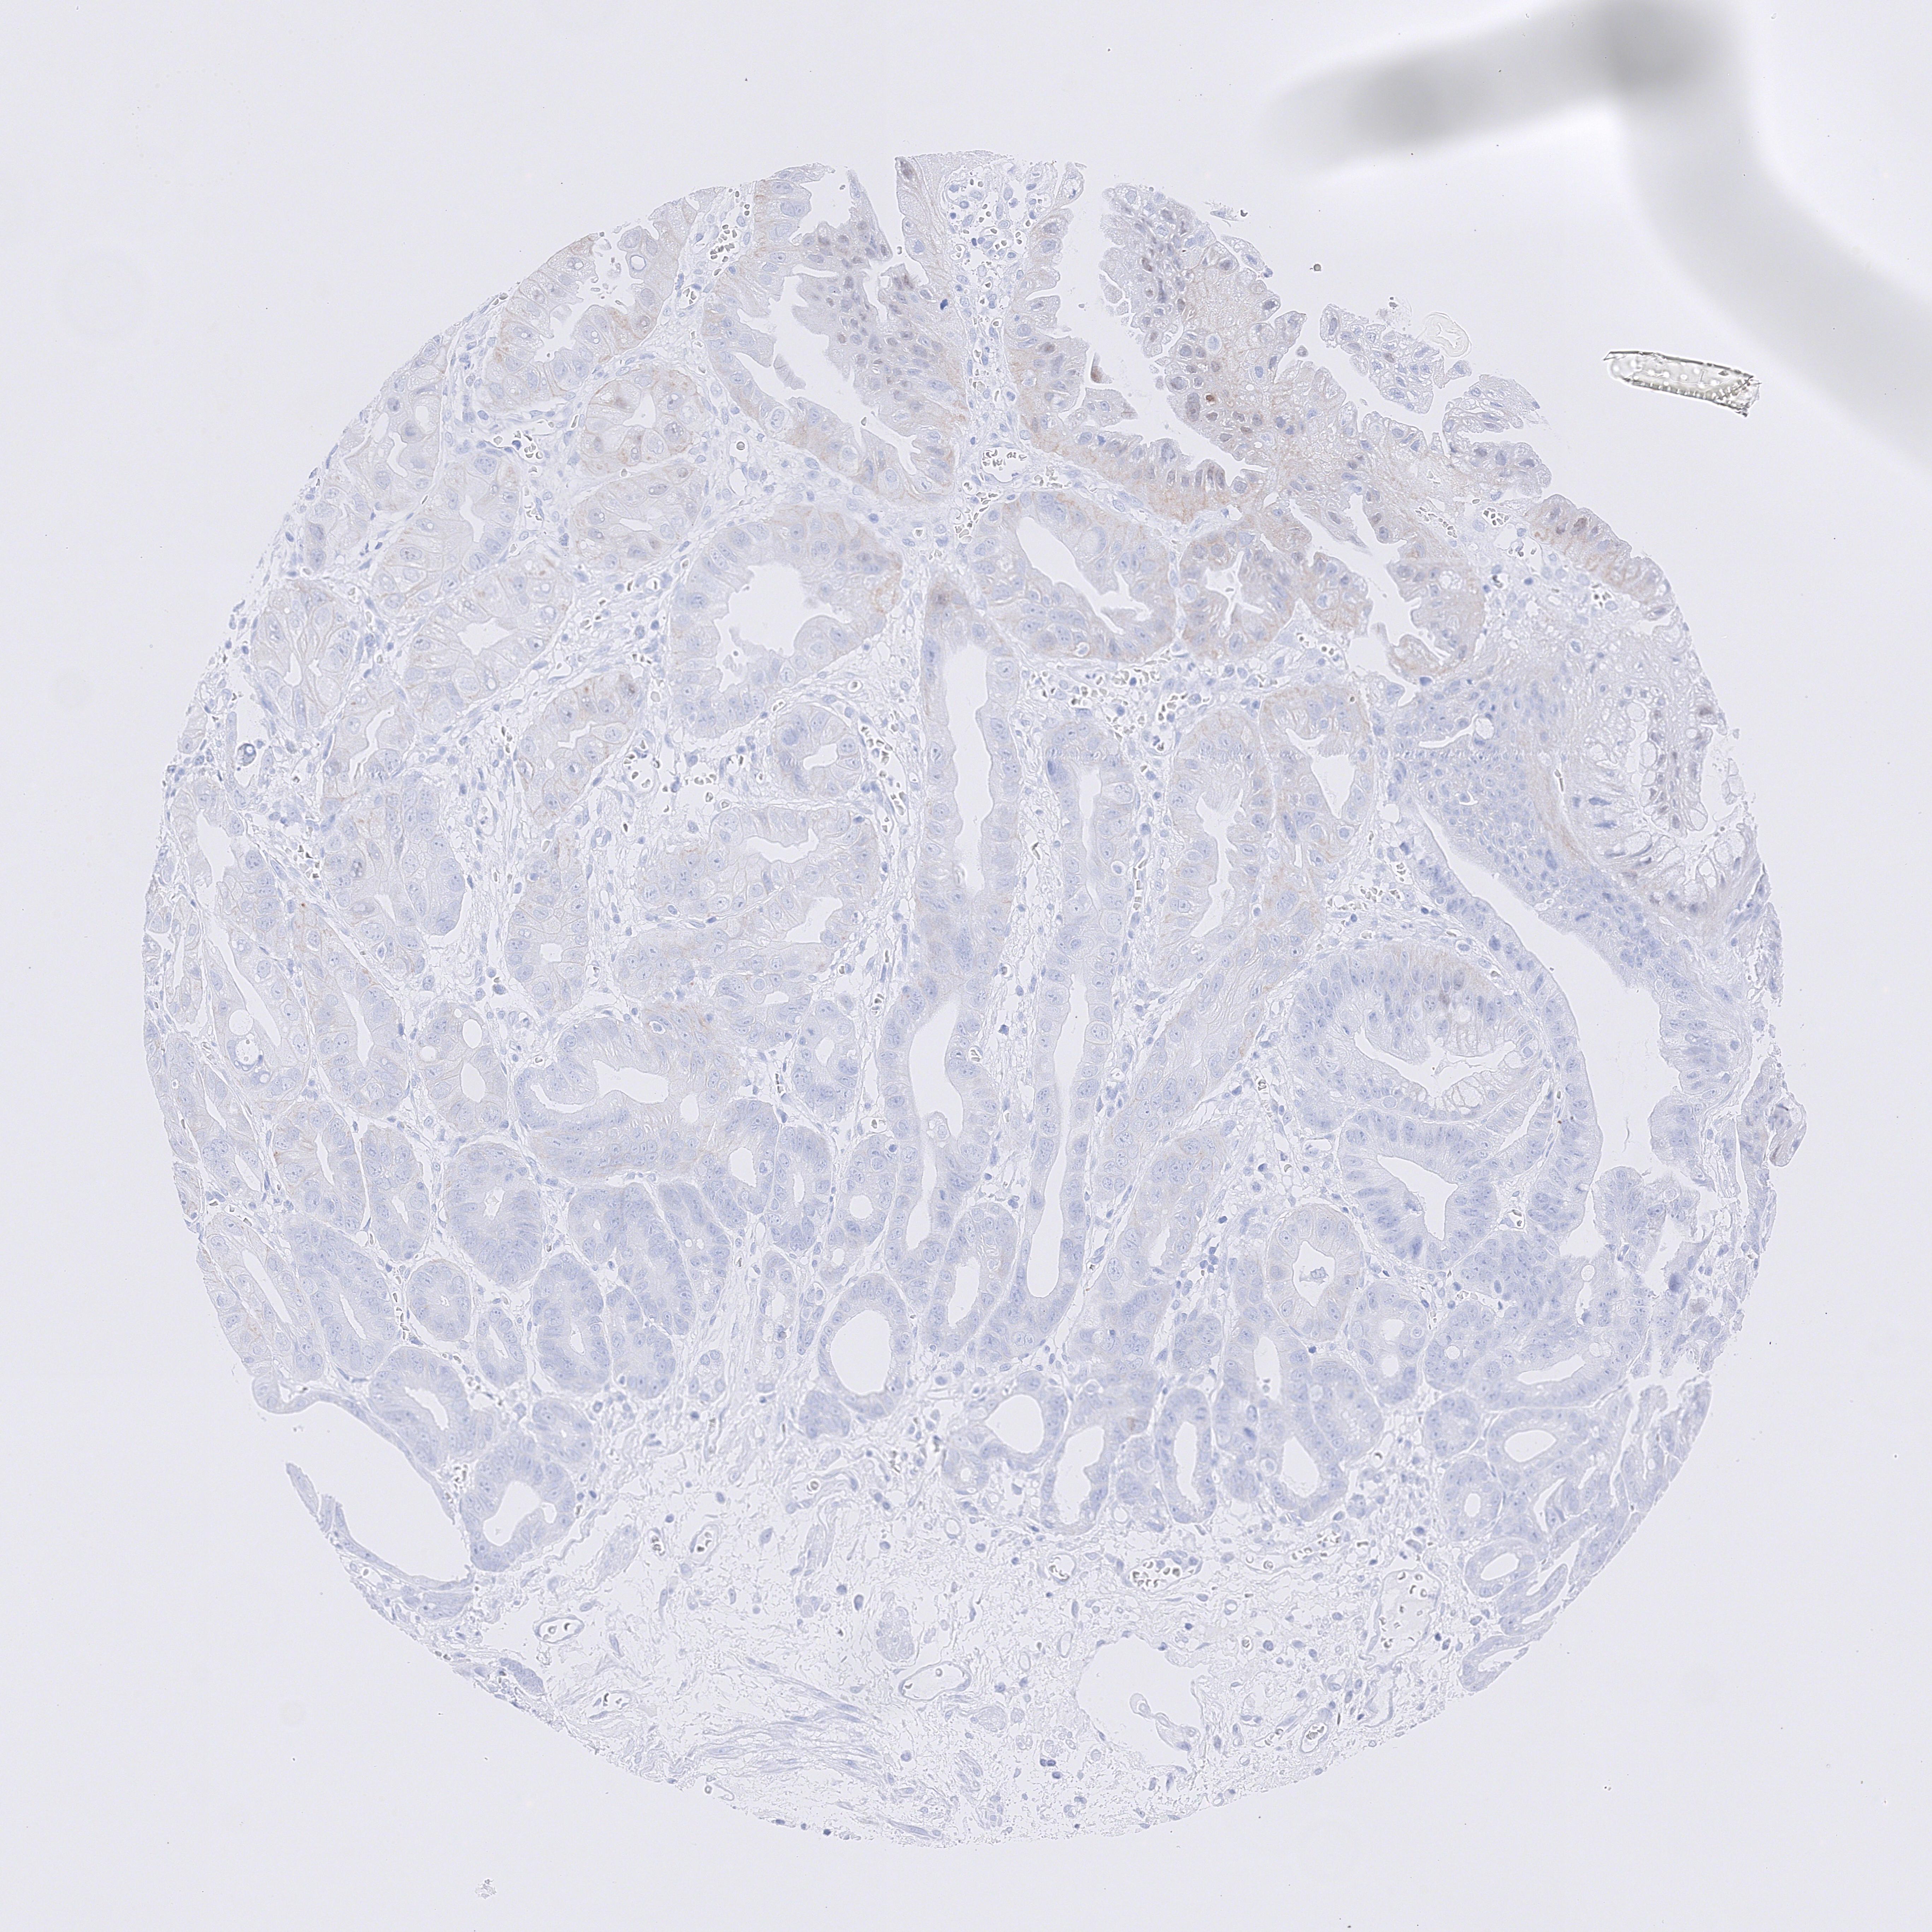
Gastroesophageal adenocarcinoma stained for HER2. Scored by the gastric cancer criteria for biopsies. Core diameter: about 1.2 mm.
Score 2+, which is equivocal.
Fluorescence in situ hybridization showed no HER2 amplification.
Final HER2 status: negative.